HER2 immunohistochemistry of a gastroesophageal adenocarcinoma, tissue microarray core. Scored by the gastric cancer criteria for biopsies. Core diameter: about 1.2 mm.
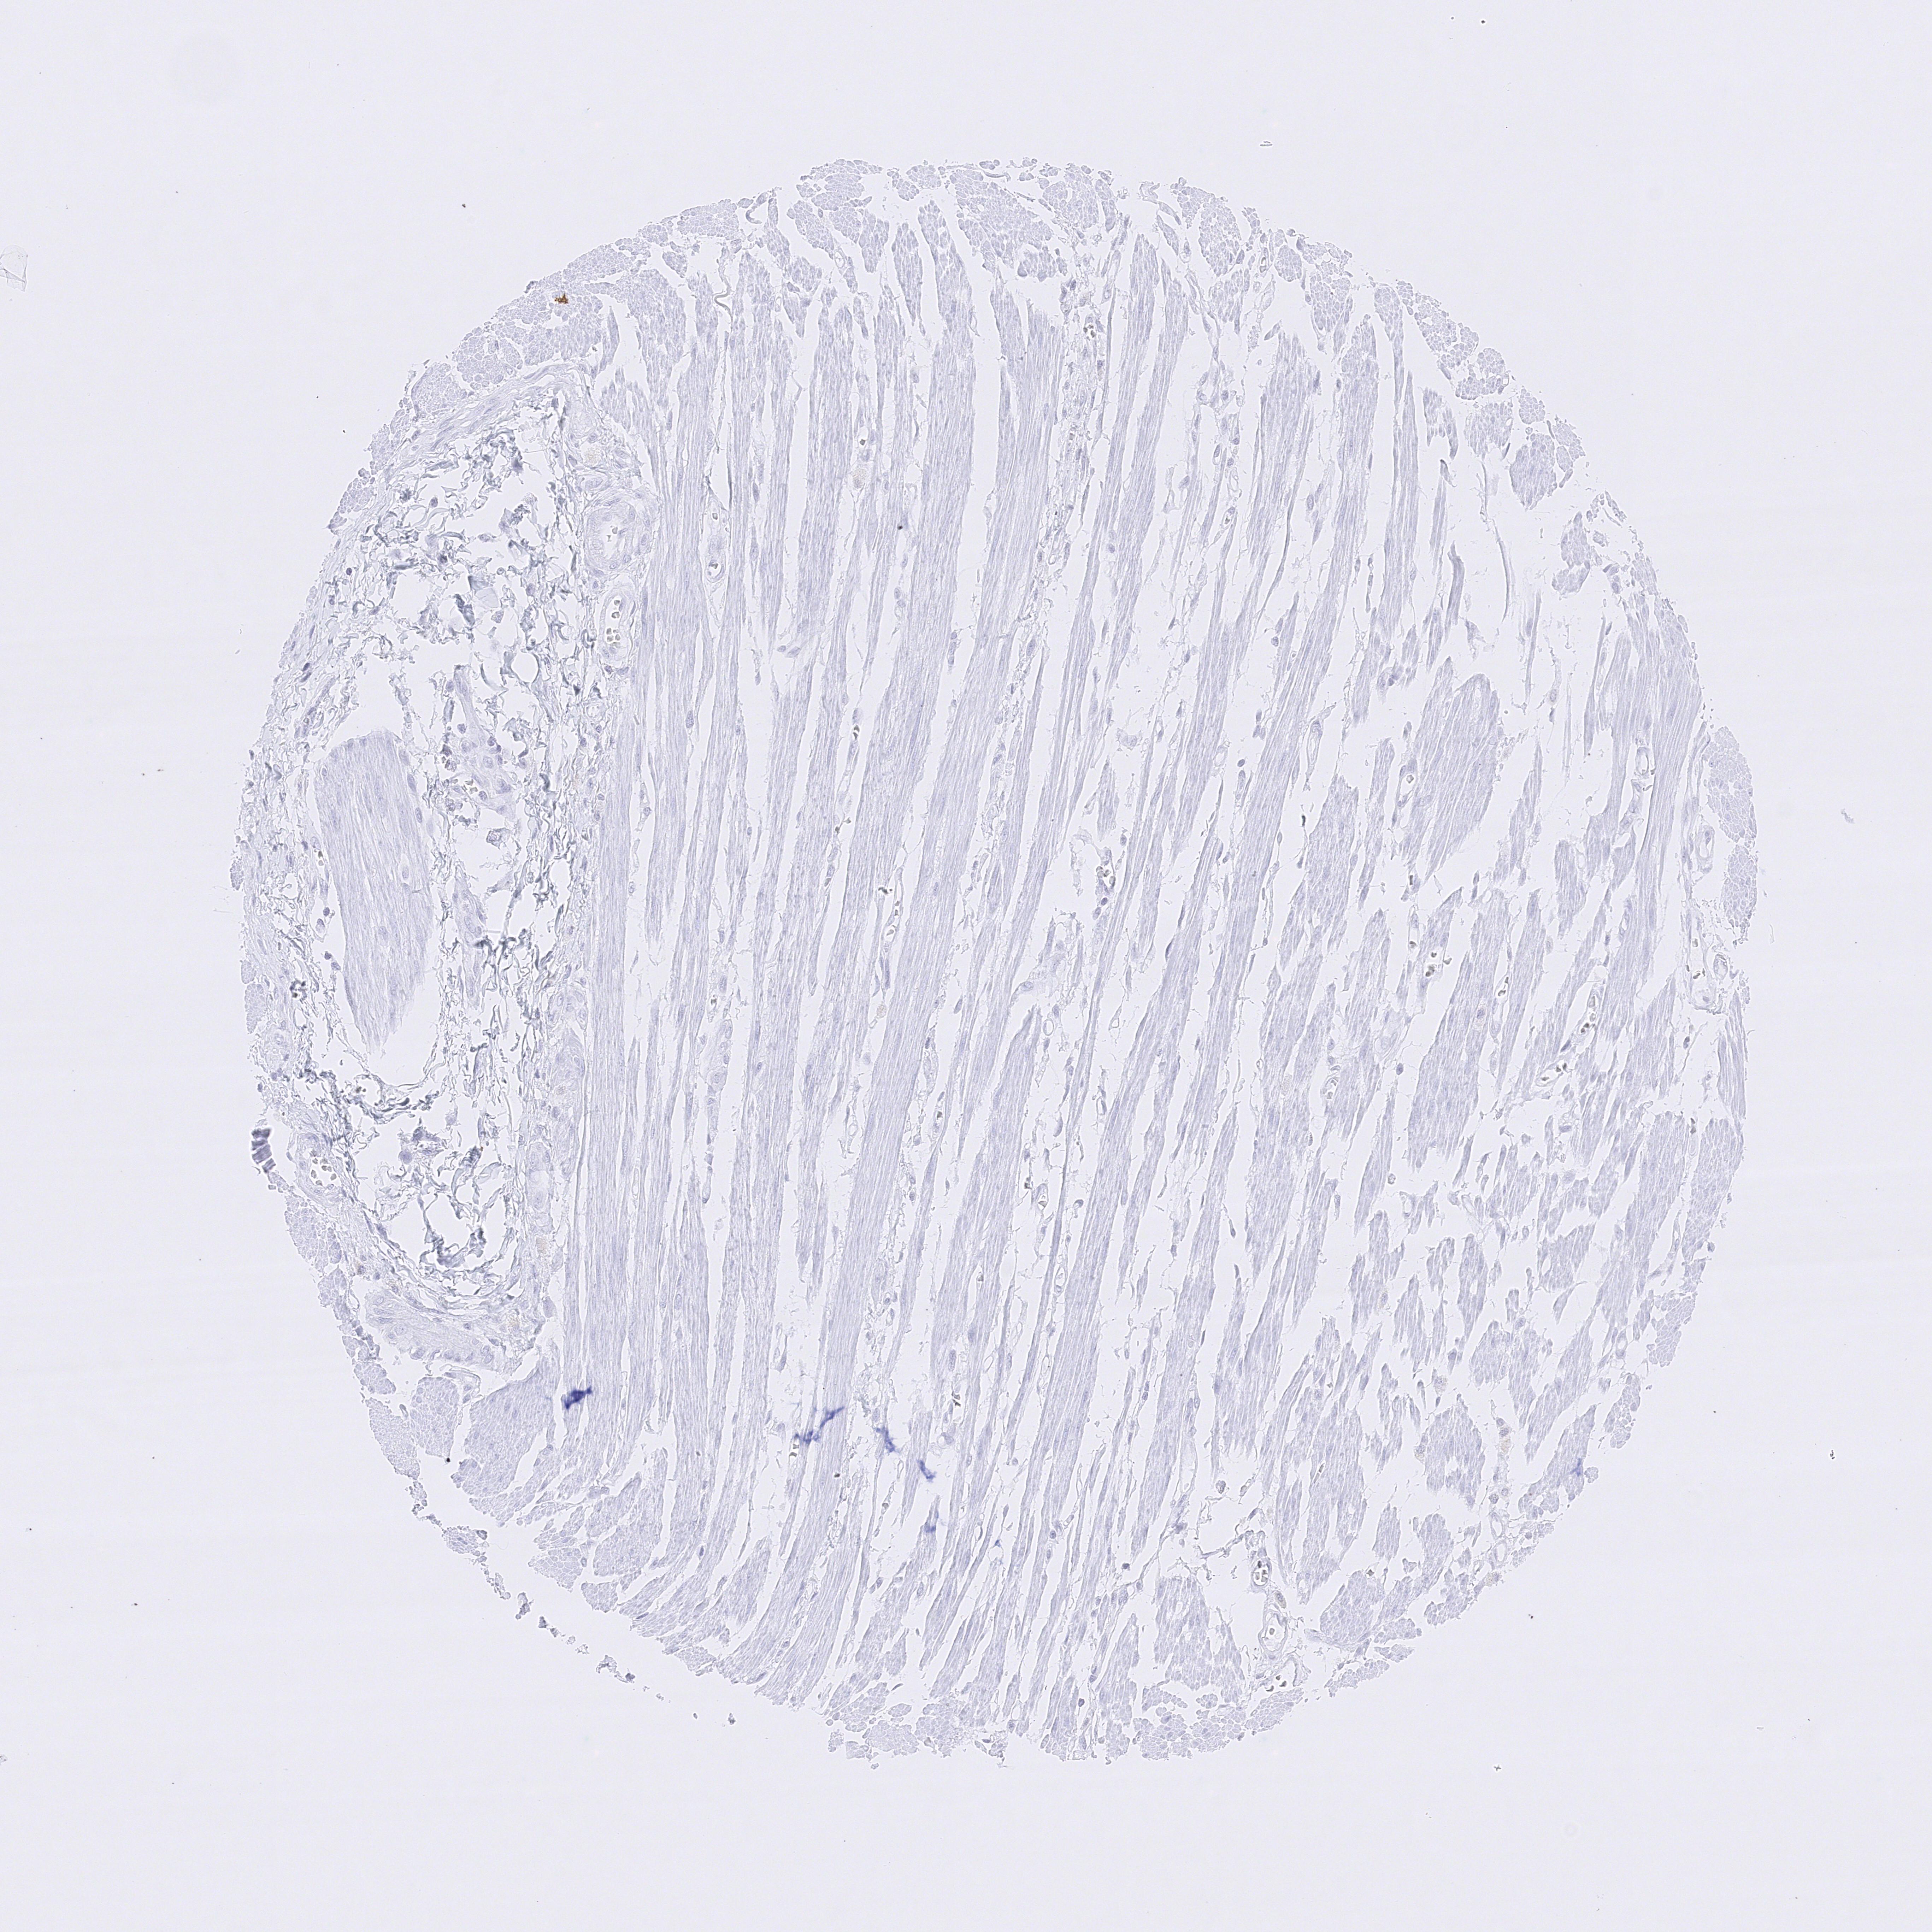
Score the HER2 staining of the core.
HER2 IHC score: 0, negative. This score means no group of 5 or more tumor cells with membrane staining.